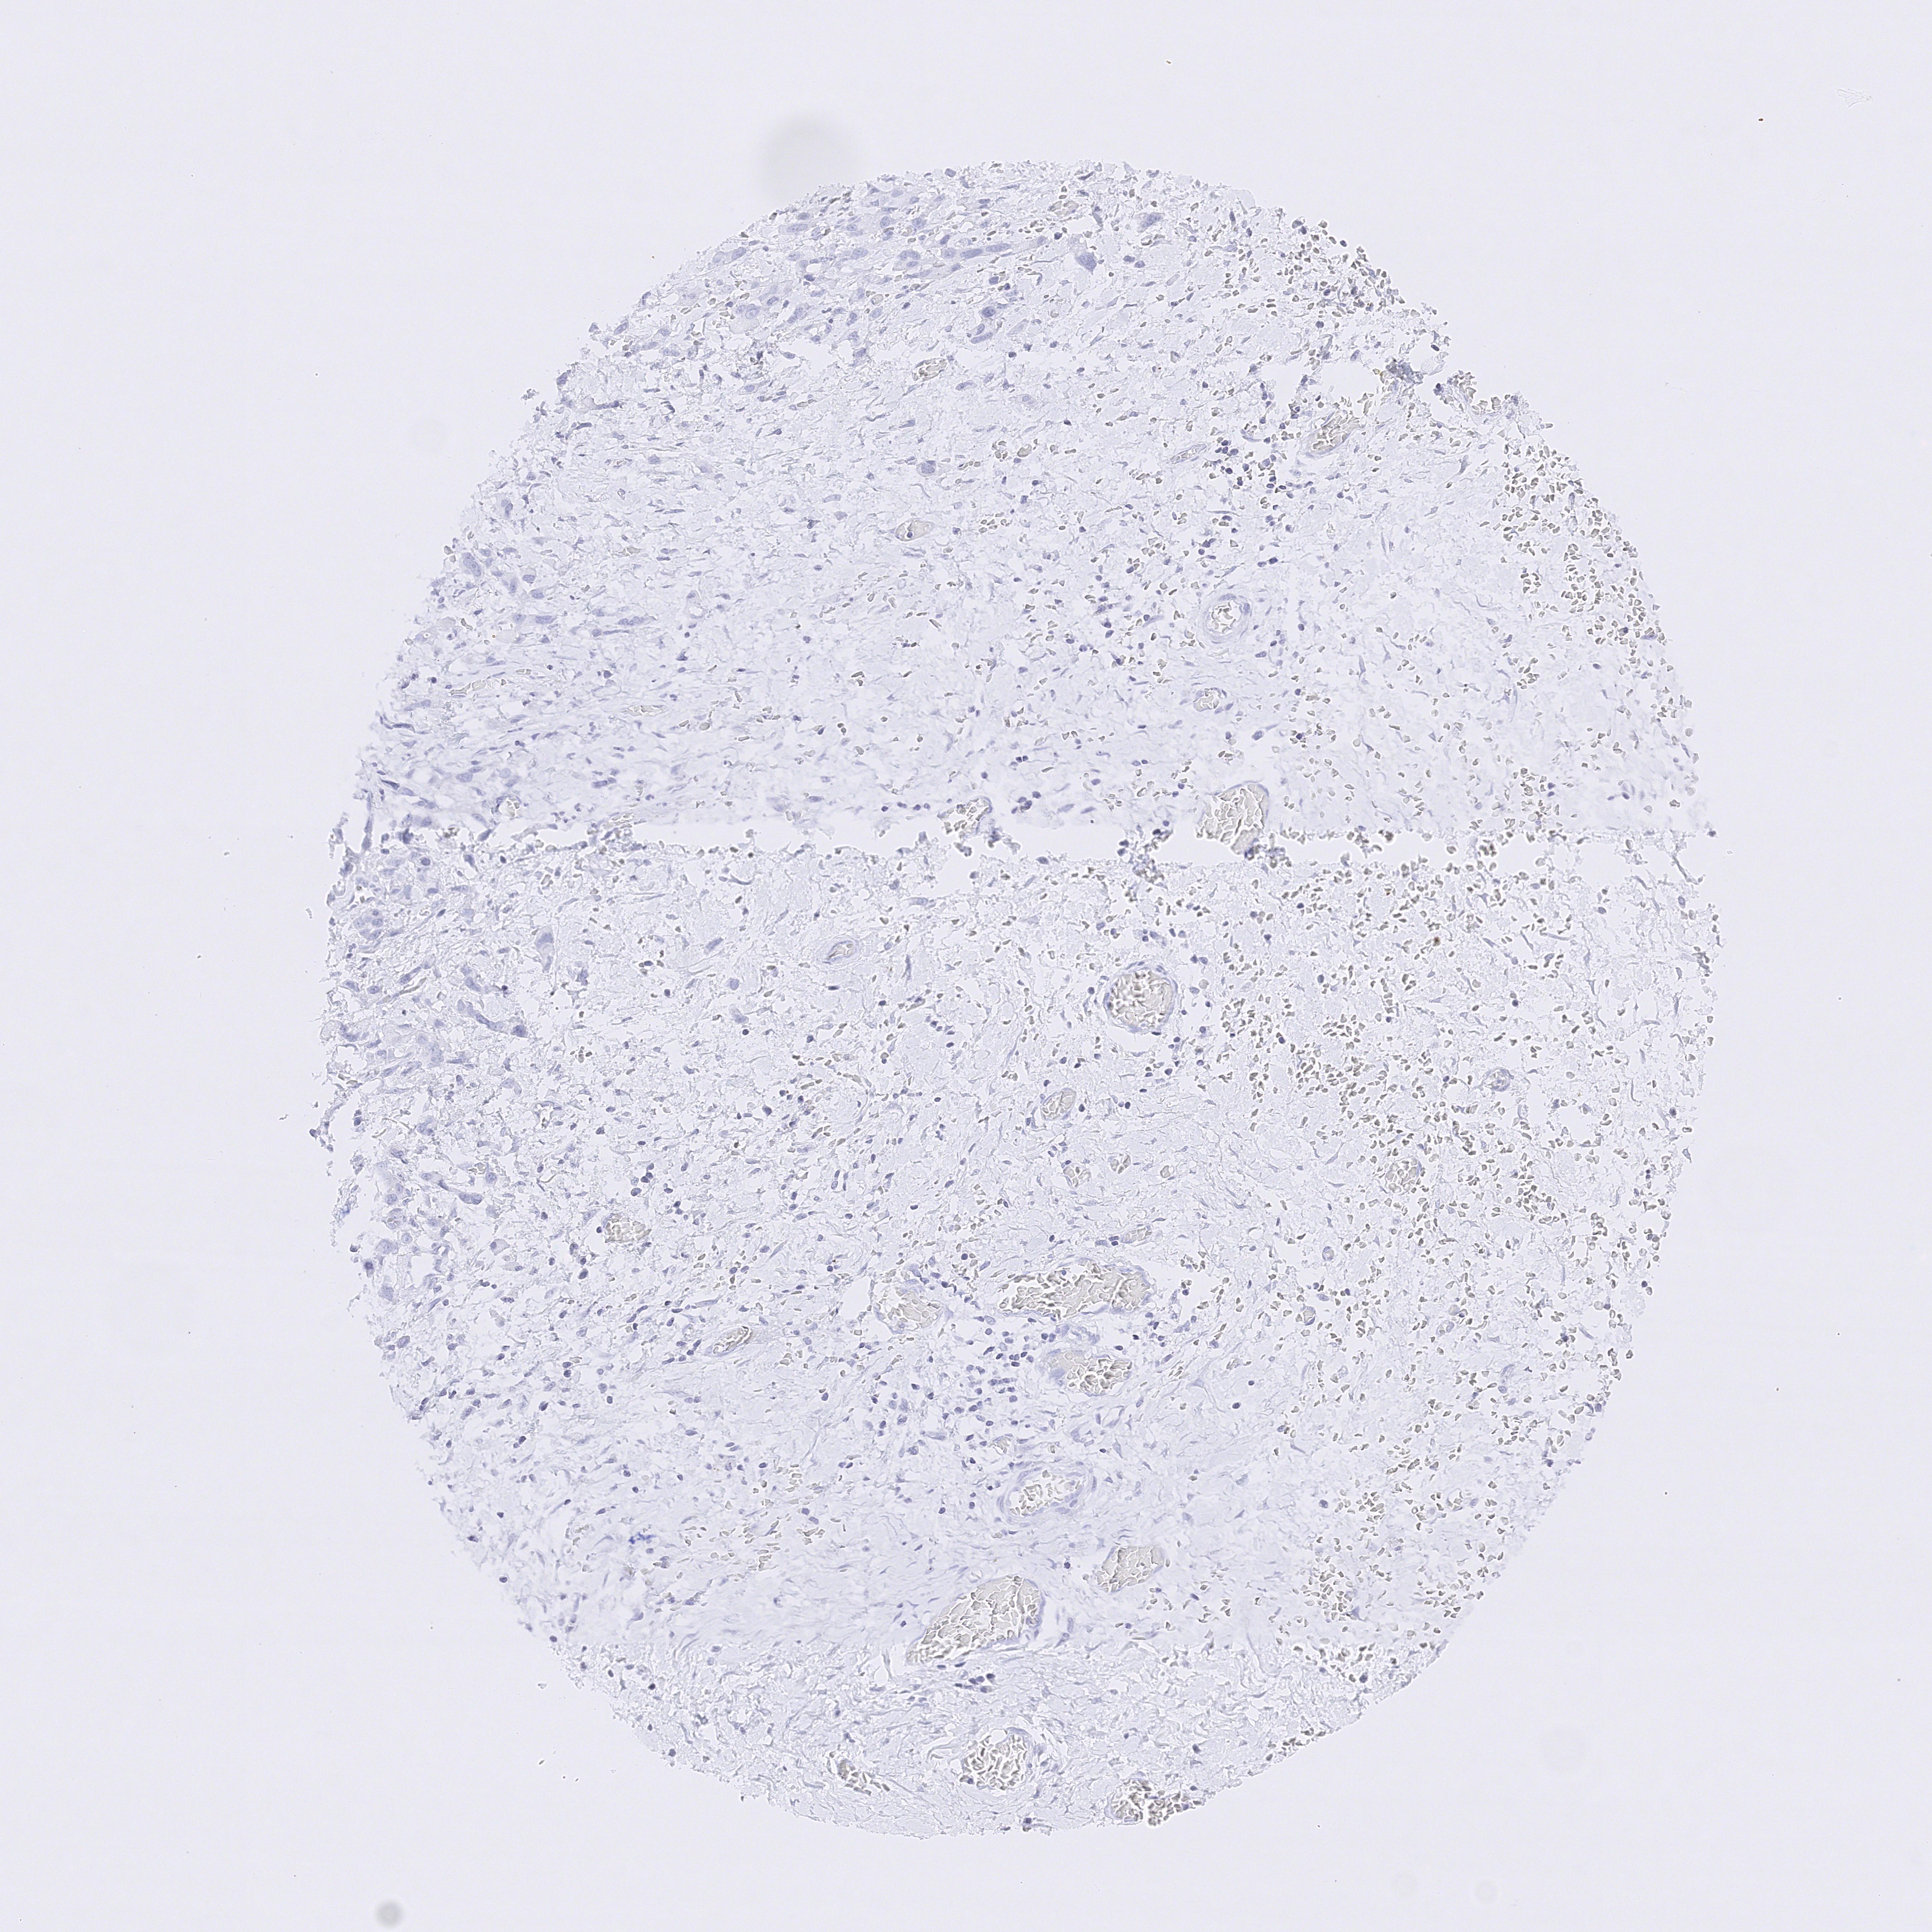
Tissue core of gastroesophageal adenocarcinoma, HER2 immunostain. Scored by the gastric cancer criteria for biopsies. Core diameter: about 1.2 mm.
HER2 IHC score 0, defined as no membrane staining, or staining in fewer than 5 tumor cells. The result is negative.